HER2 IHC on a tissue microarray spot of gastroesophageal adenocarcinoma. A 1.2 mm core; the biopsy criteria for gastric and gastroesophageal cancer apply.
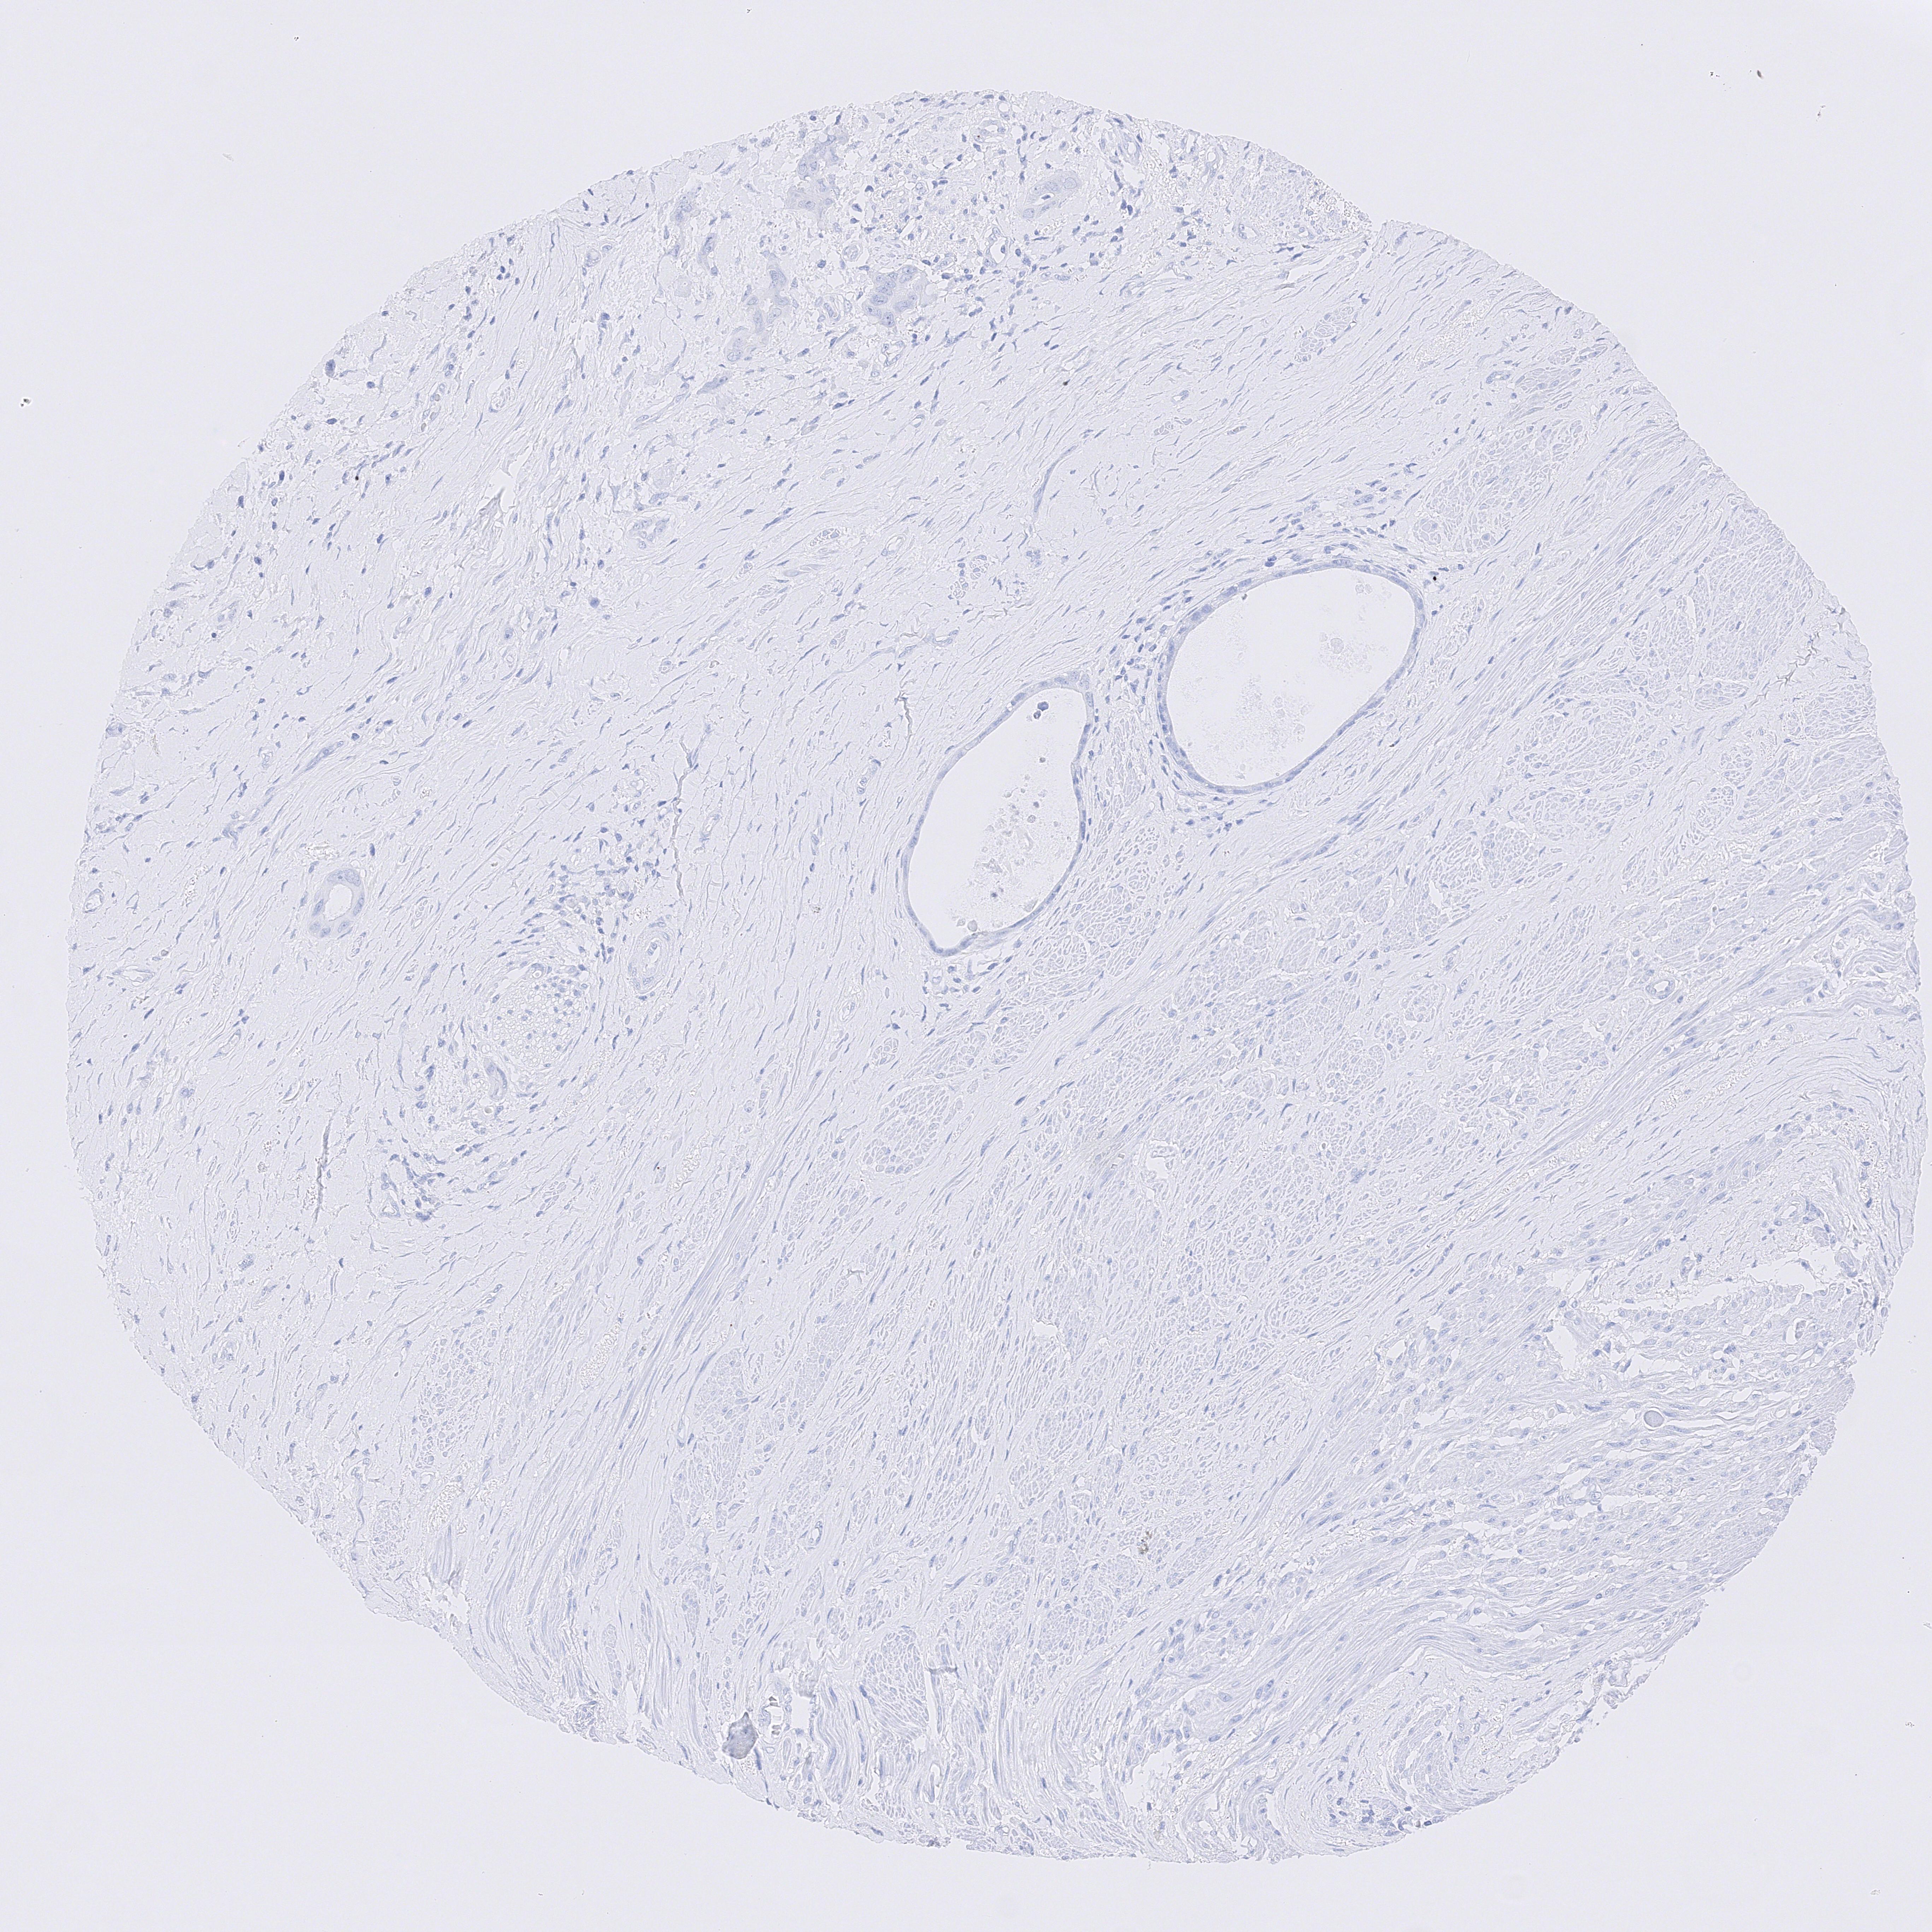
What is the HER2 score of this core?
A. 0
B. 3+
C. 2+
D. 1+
A. 0